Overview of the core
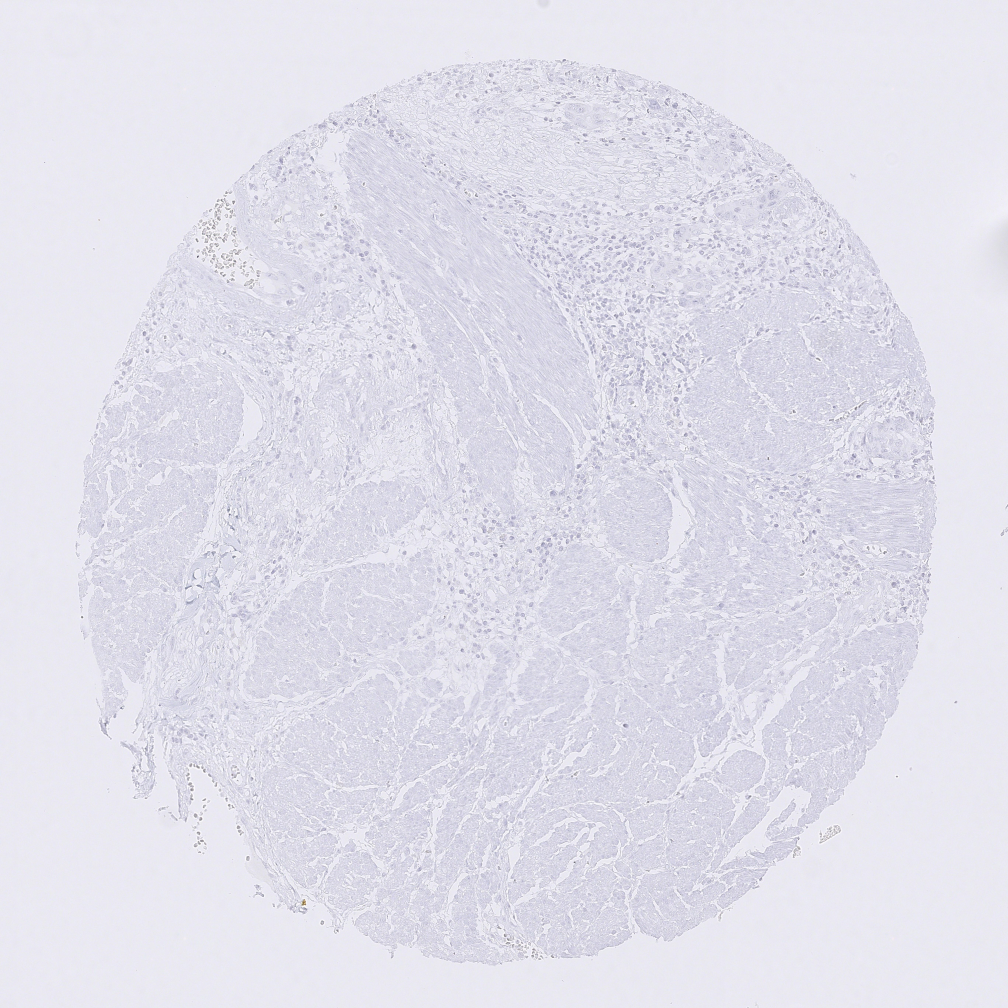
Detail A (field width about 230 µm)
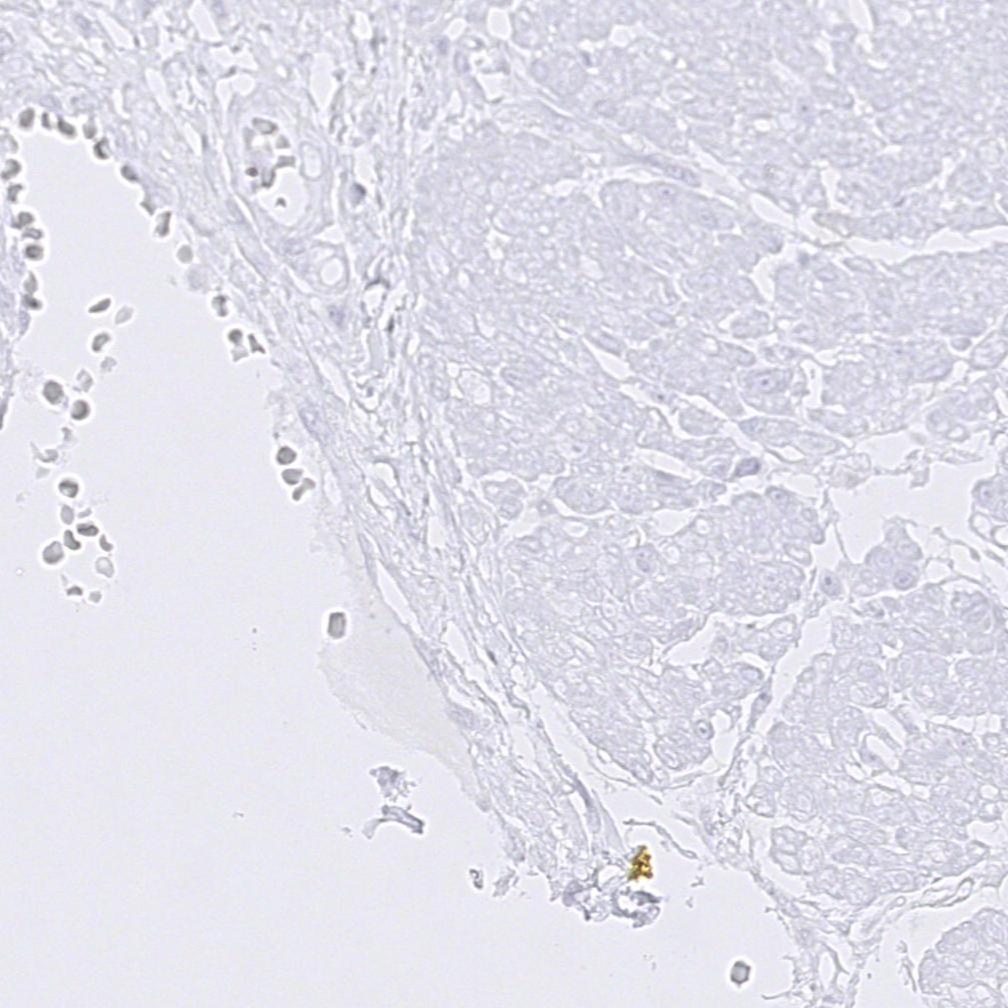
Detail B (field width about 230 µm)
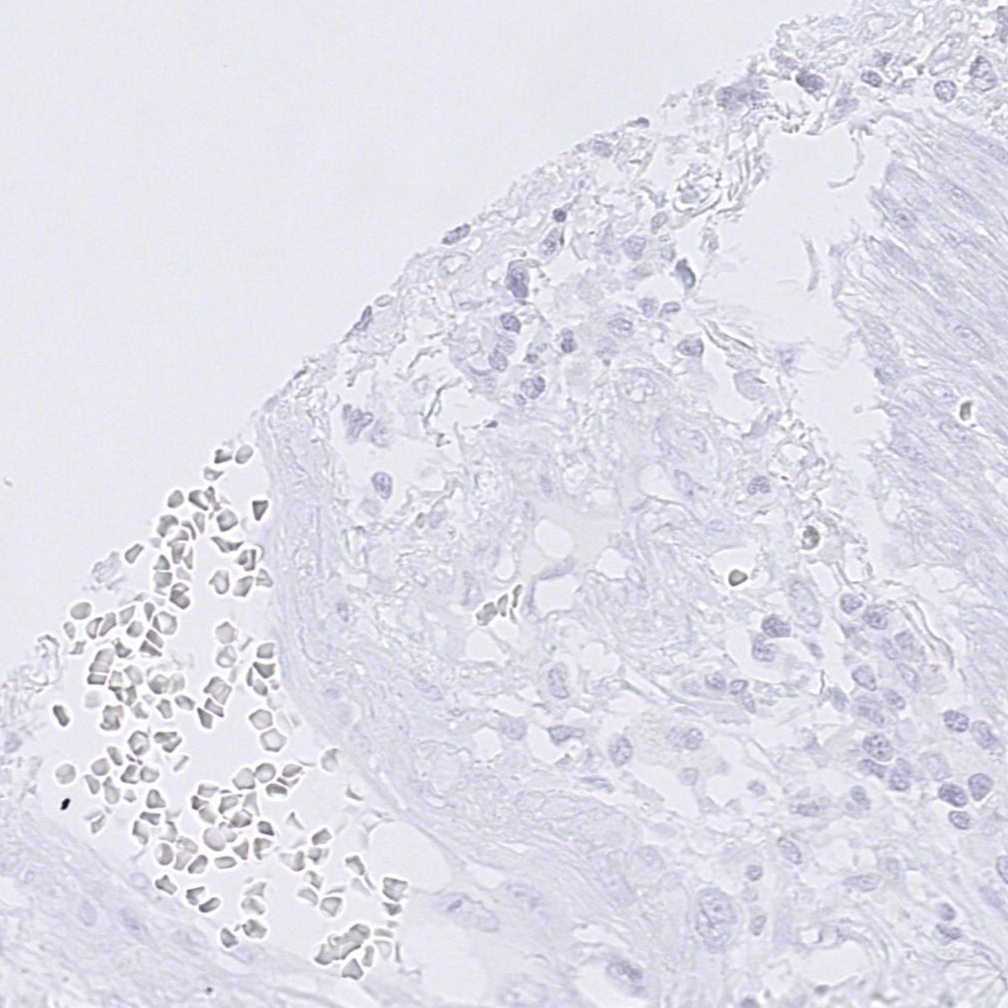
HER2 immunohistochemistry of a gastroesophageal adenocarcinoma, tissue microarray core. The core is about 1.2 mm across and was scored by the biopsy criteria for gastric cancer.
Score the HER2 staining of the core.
IHC score 0, negative.